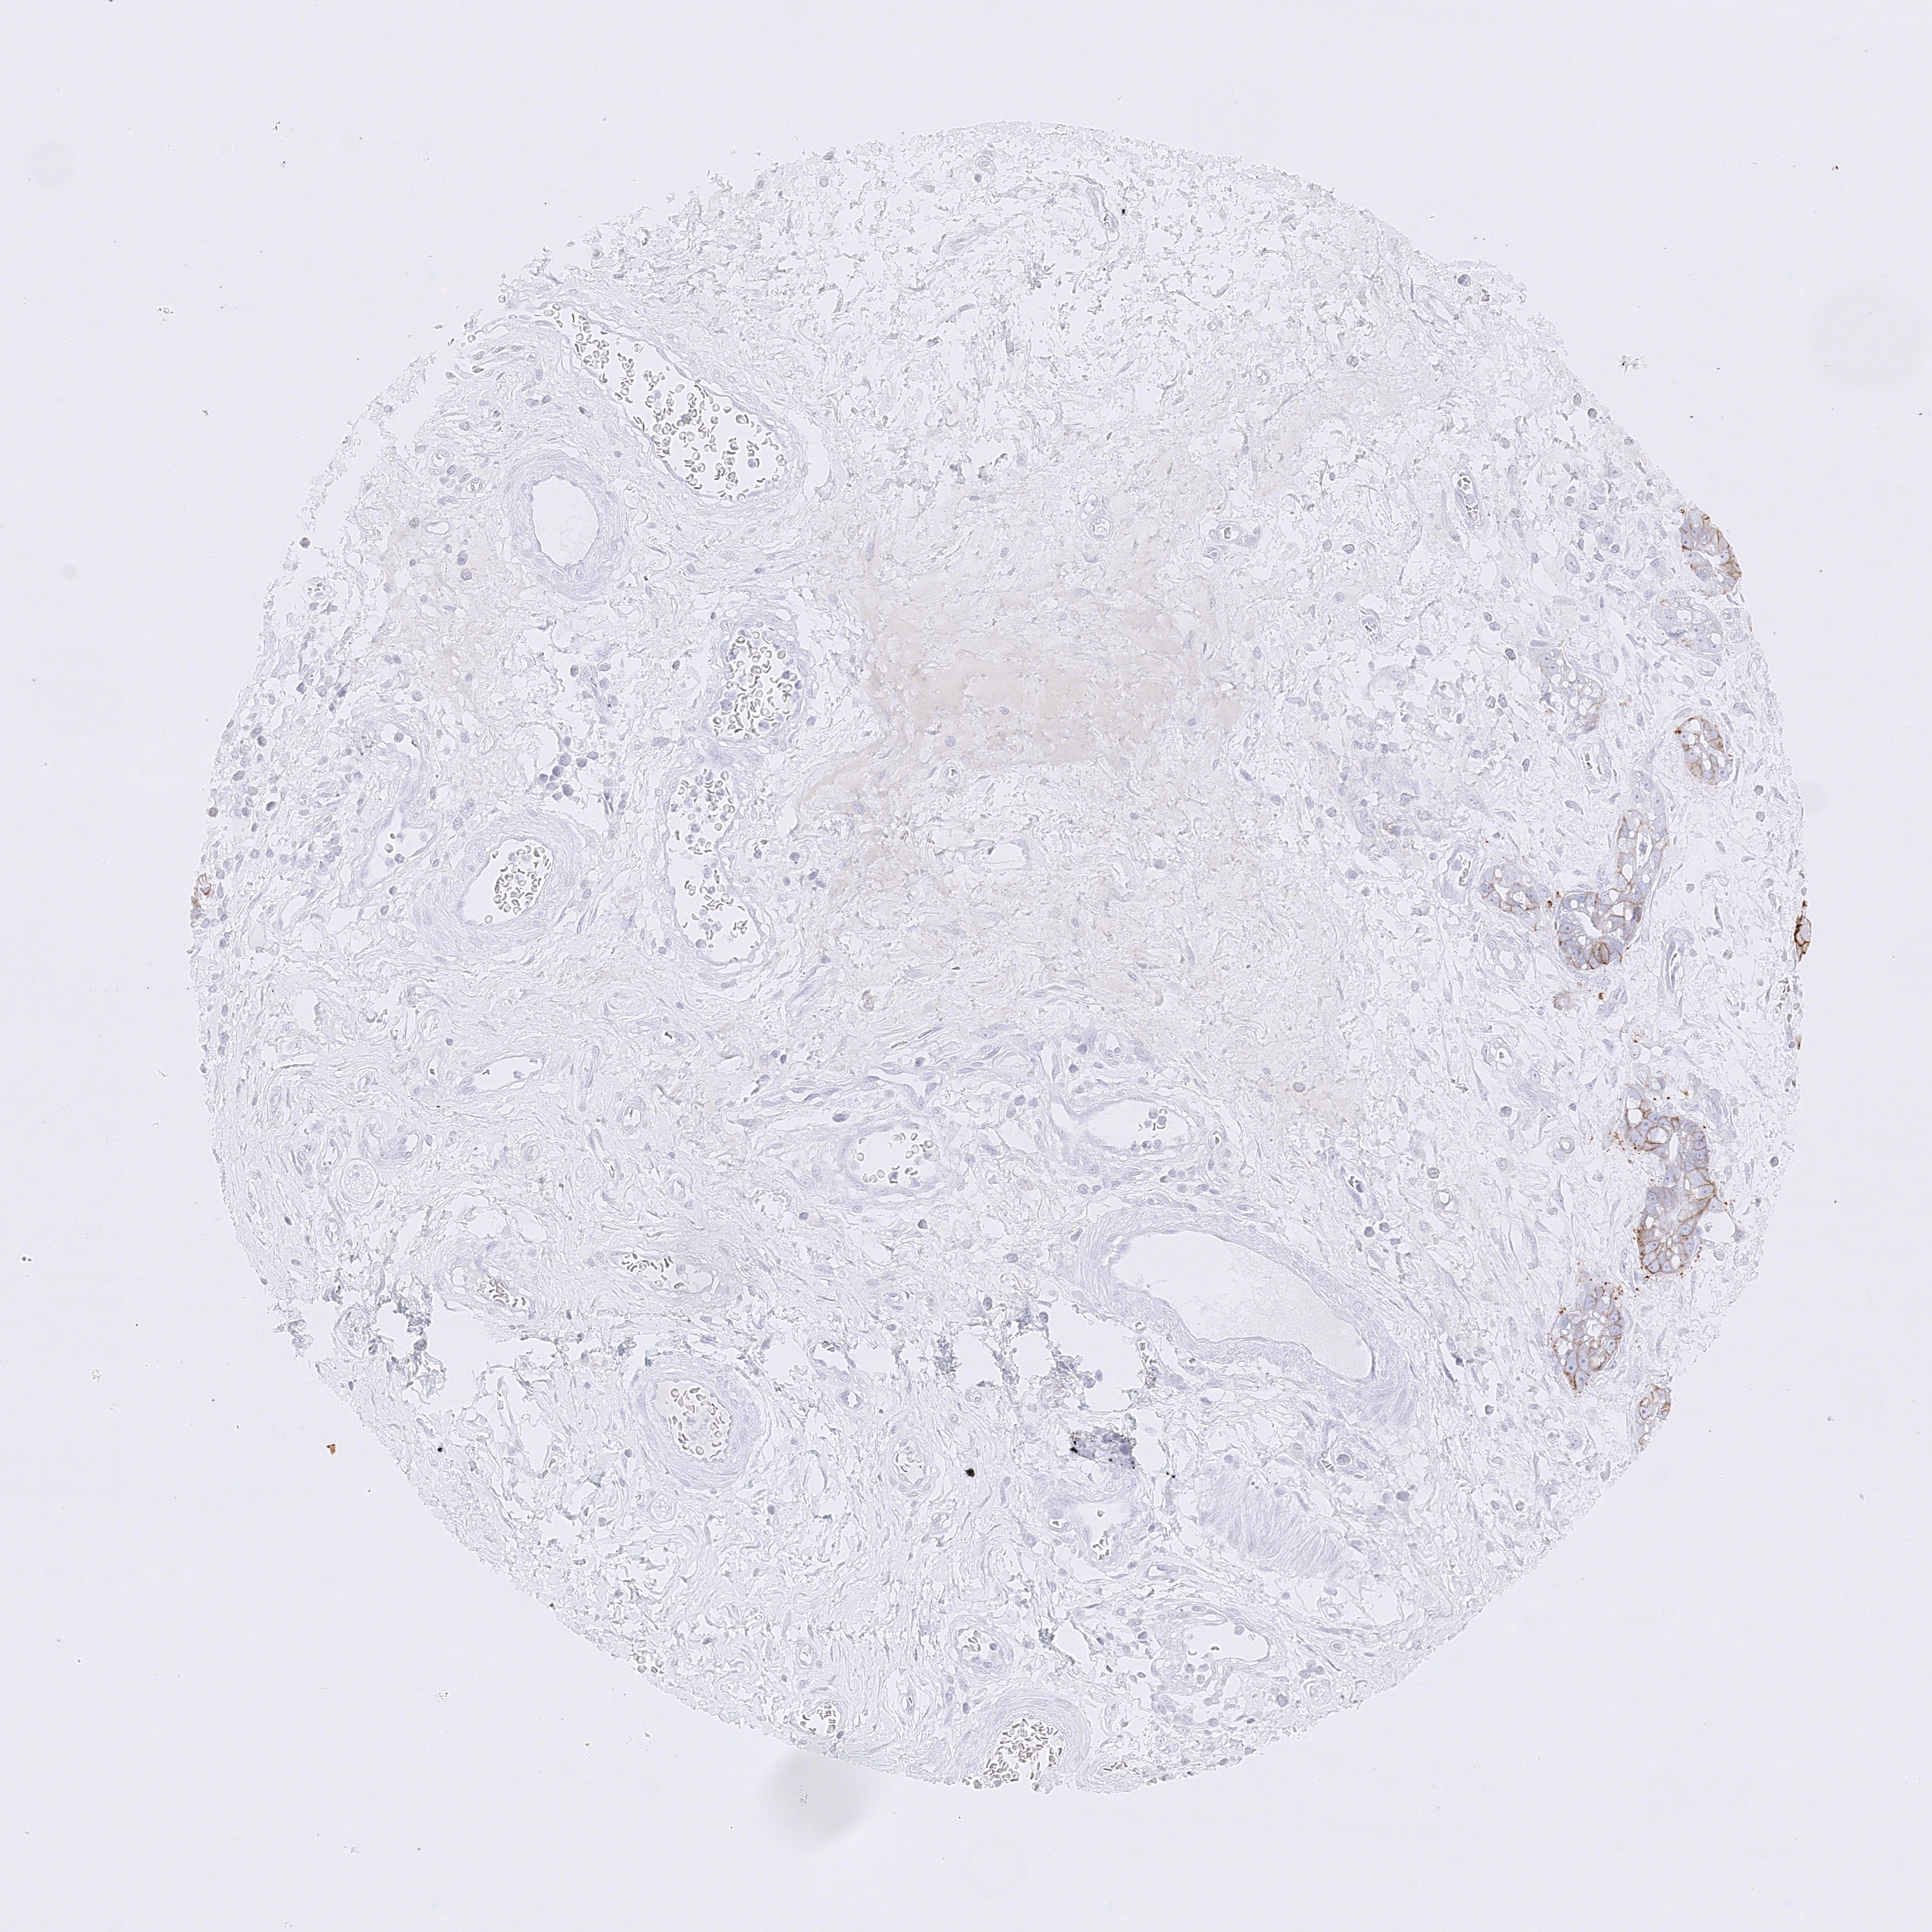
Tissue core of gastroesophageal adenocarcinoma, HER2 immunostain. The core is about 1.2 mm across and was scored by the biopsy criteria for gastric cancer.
{"her2_score": "1+", "interpretation": "negative"}